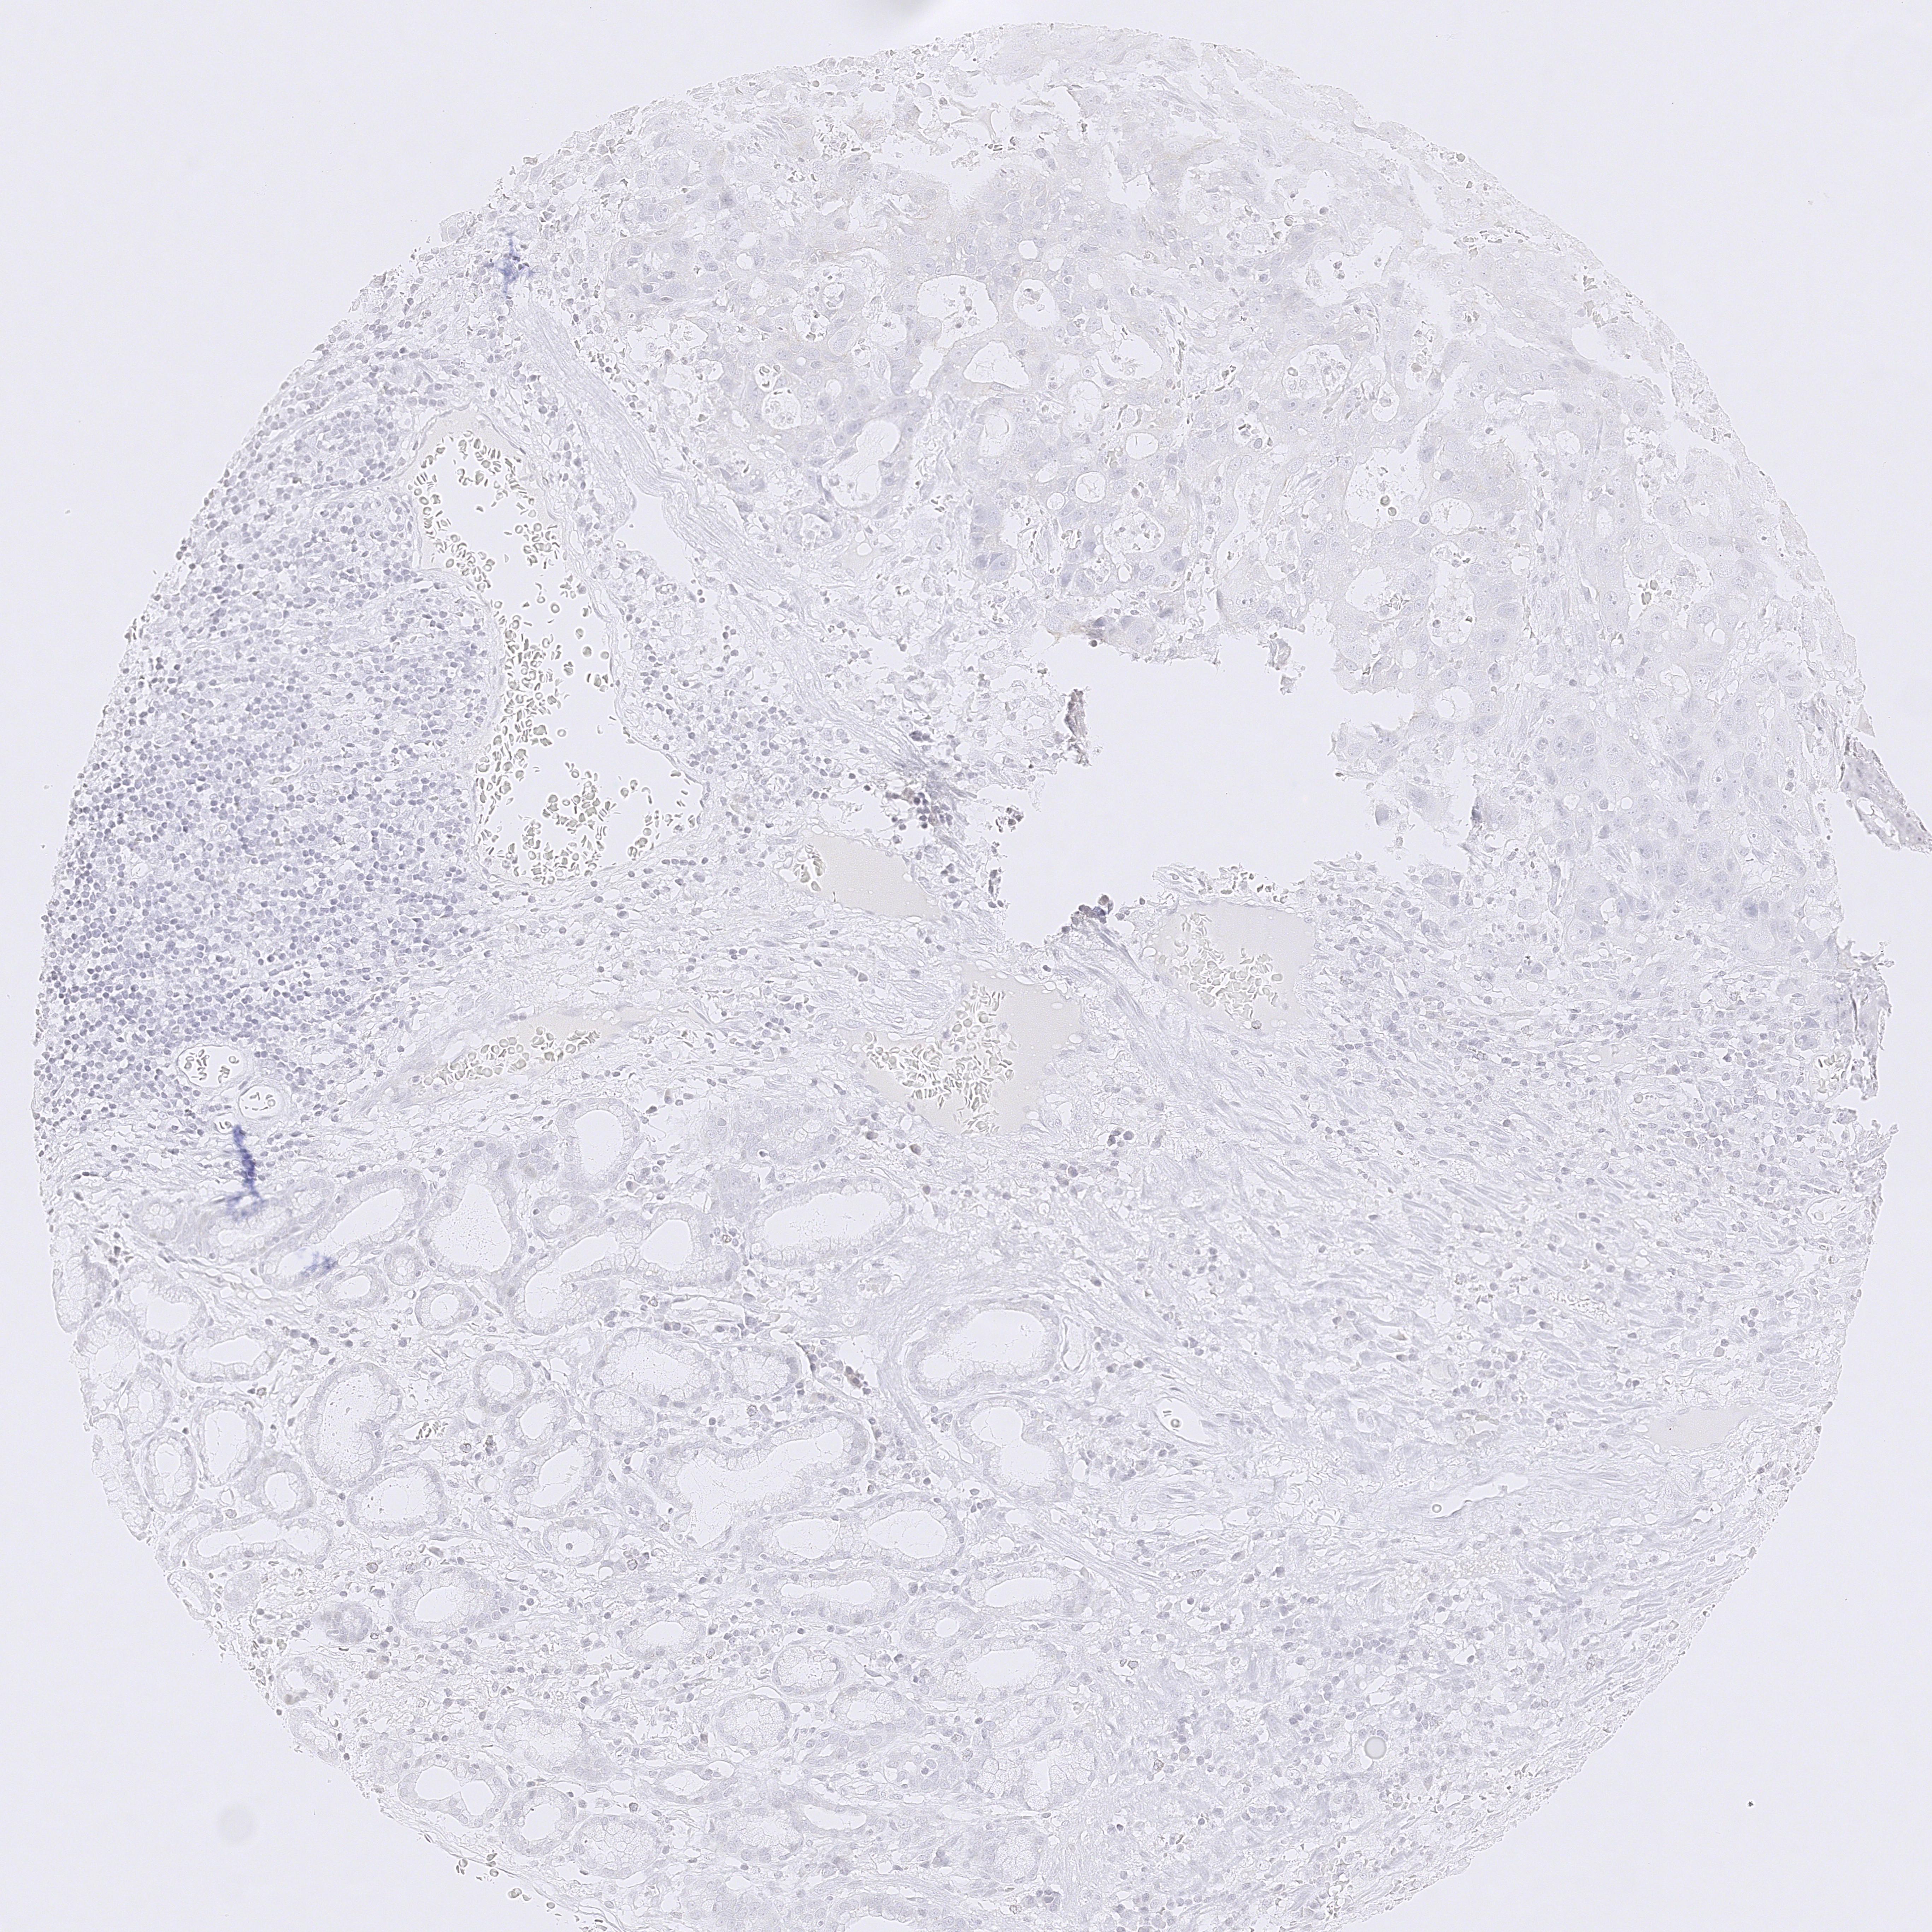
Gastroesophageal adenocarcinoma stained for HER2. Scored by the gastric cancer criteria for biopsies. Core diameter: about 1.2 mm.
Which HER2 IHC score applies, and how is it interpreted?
HER2 score: 0, negative. This score means no membrane staining, or staining in fewer than 5 tumor cells.